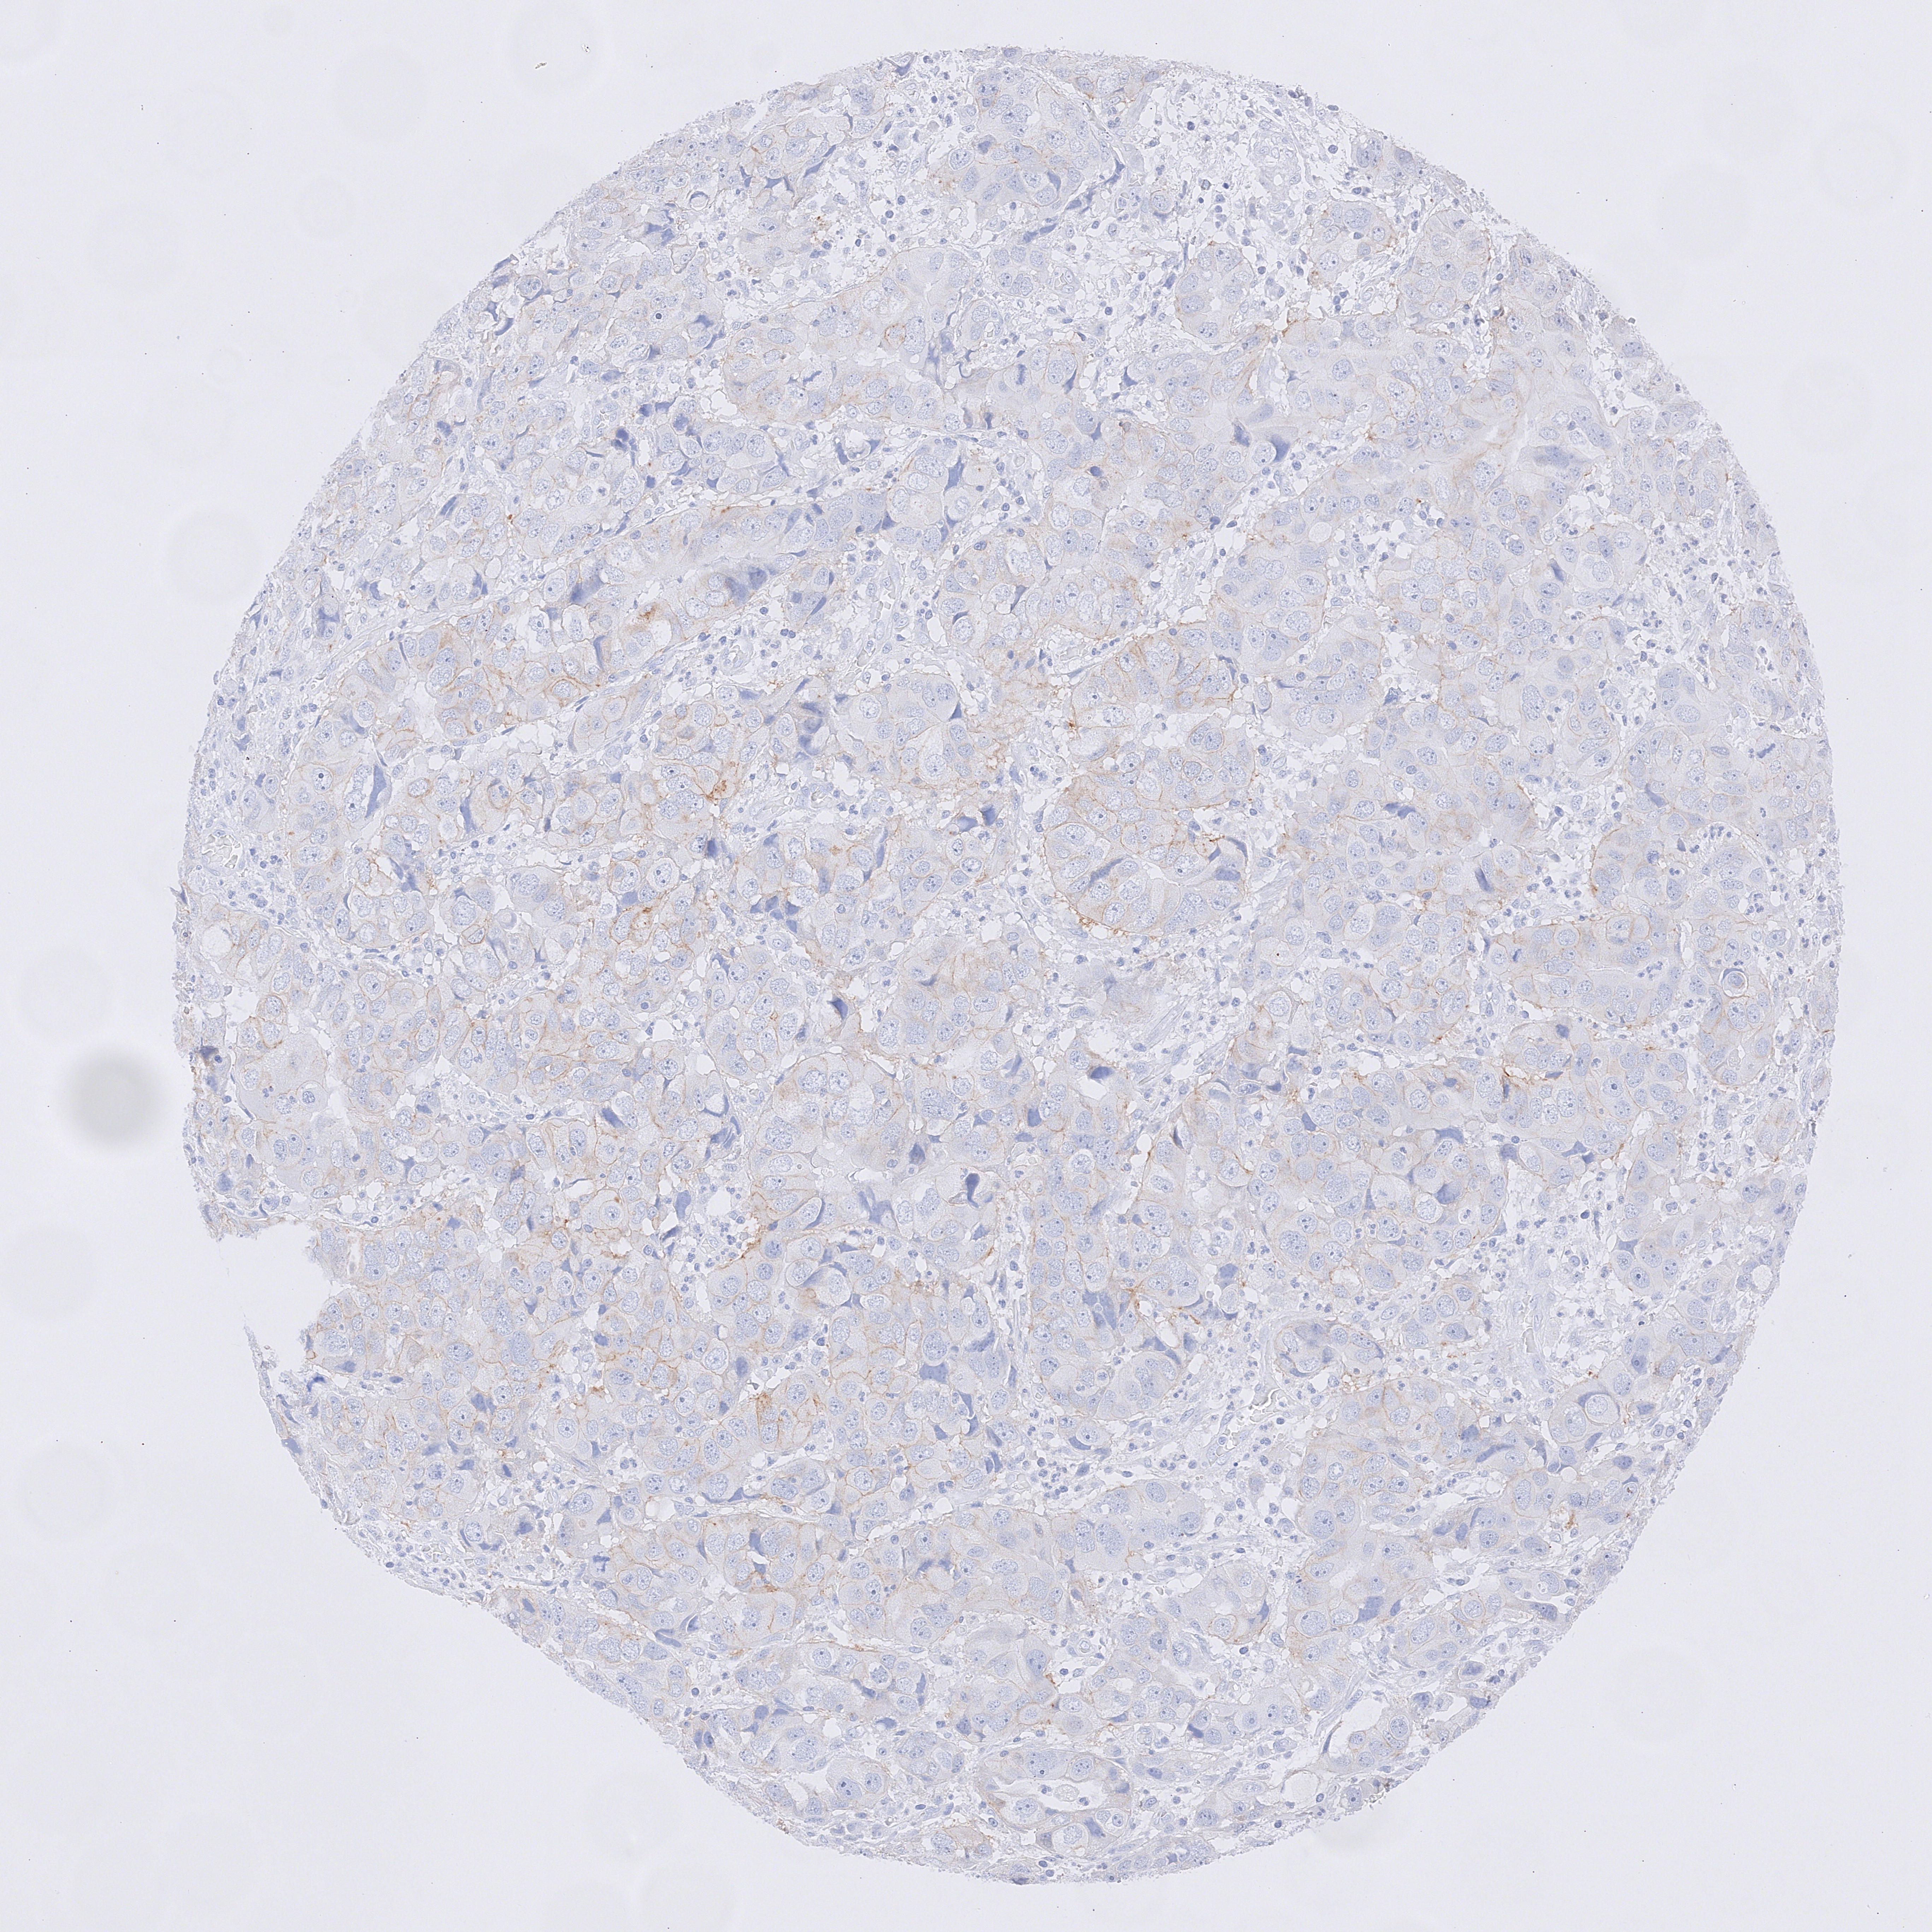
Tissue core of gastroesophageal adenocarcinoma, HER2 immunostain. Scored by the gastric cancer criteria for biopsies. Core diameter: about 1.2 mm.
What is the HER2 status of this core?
This core's HER2 status is negative.